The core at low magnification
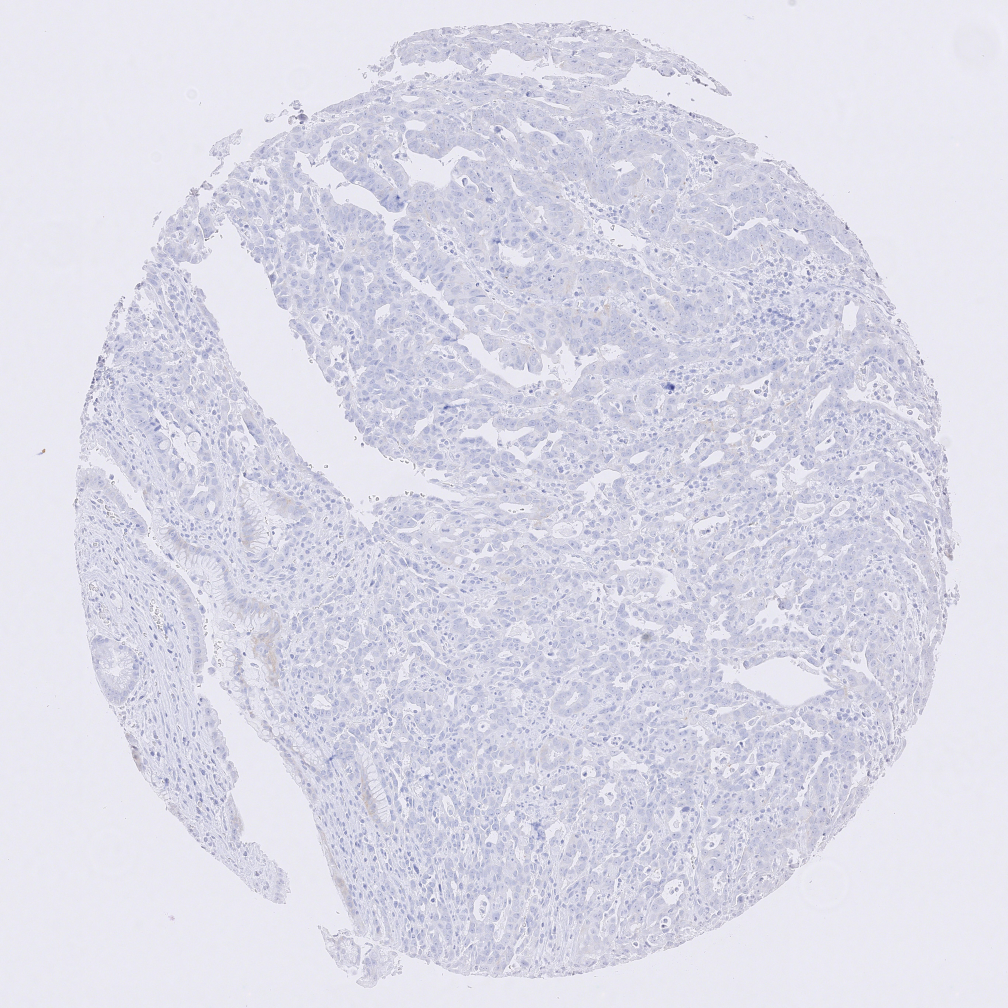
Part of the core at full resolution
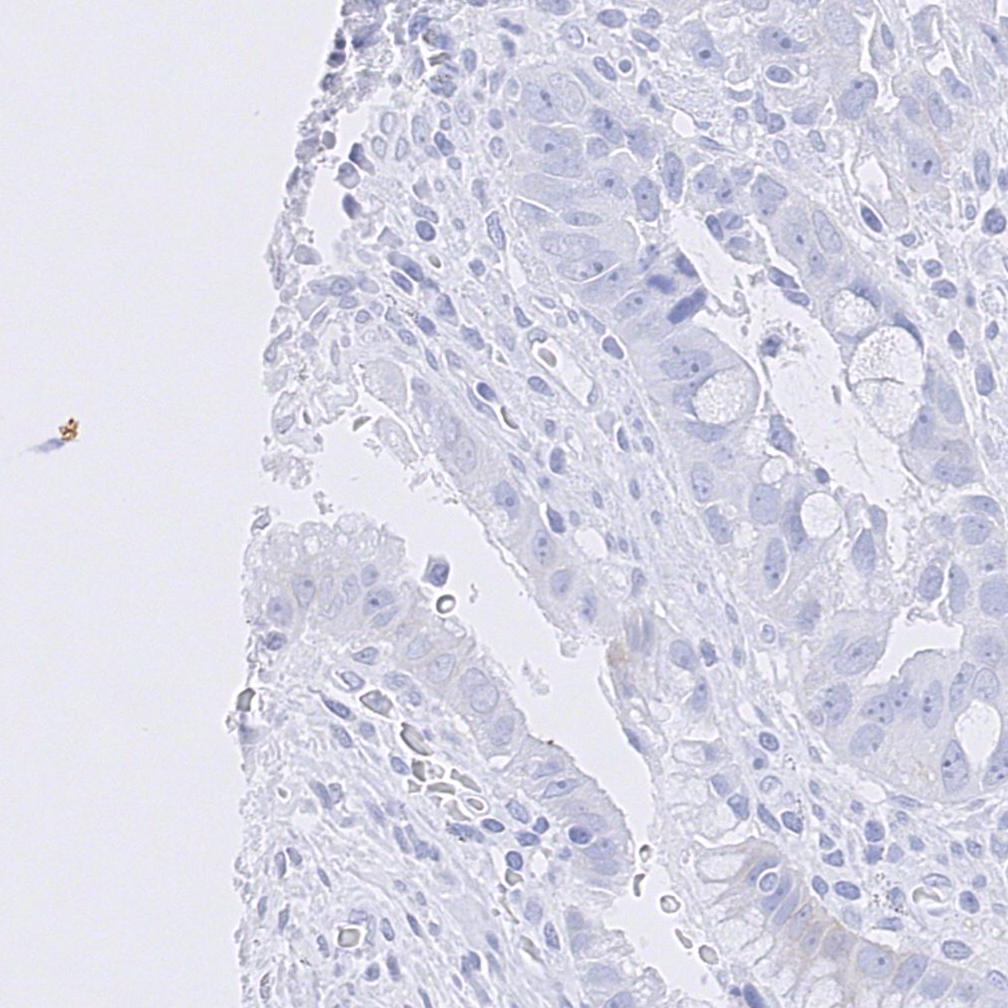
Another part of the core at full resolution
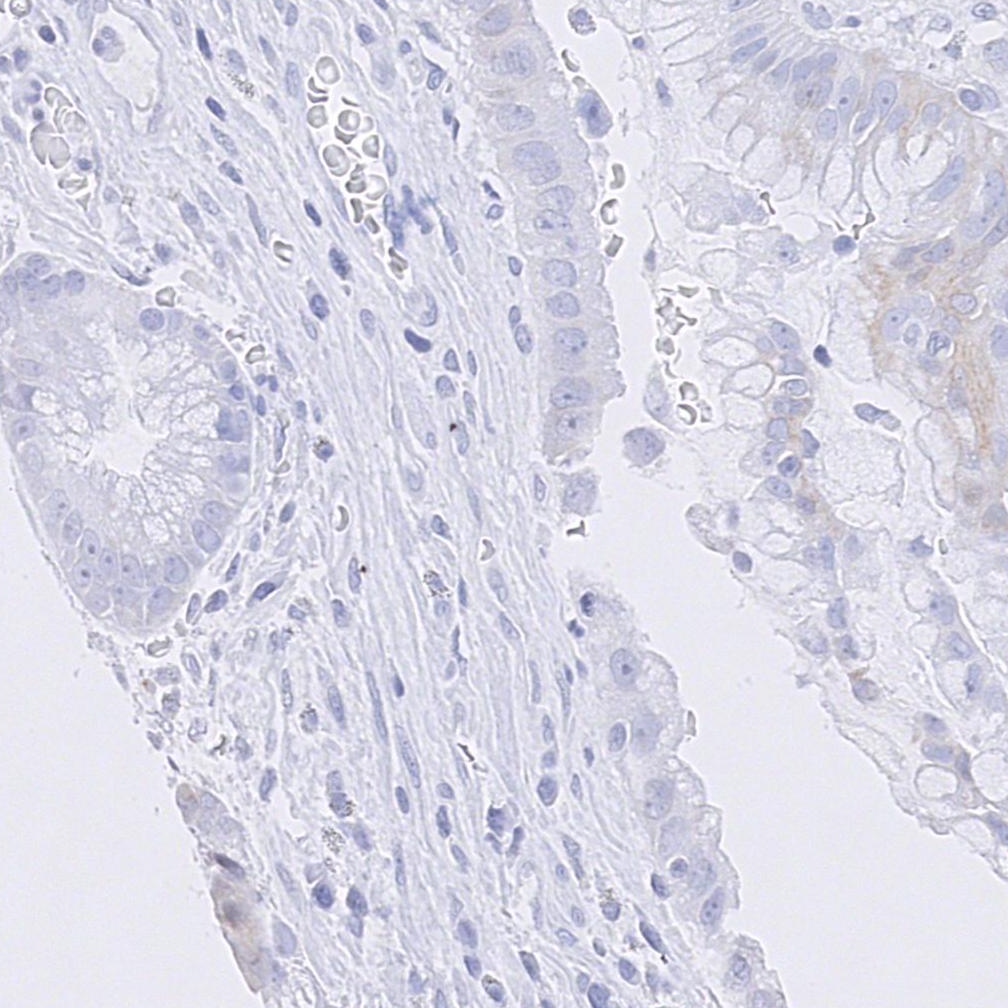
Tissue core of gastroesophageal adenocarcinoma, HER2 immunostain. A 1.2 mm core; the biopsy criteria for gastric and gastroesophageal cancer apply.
HER2 score: 0
Interpretation: negative